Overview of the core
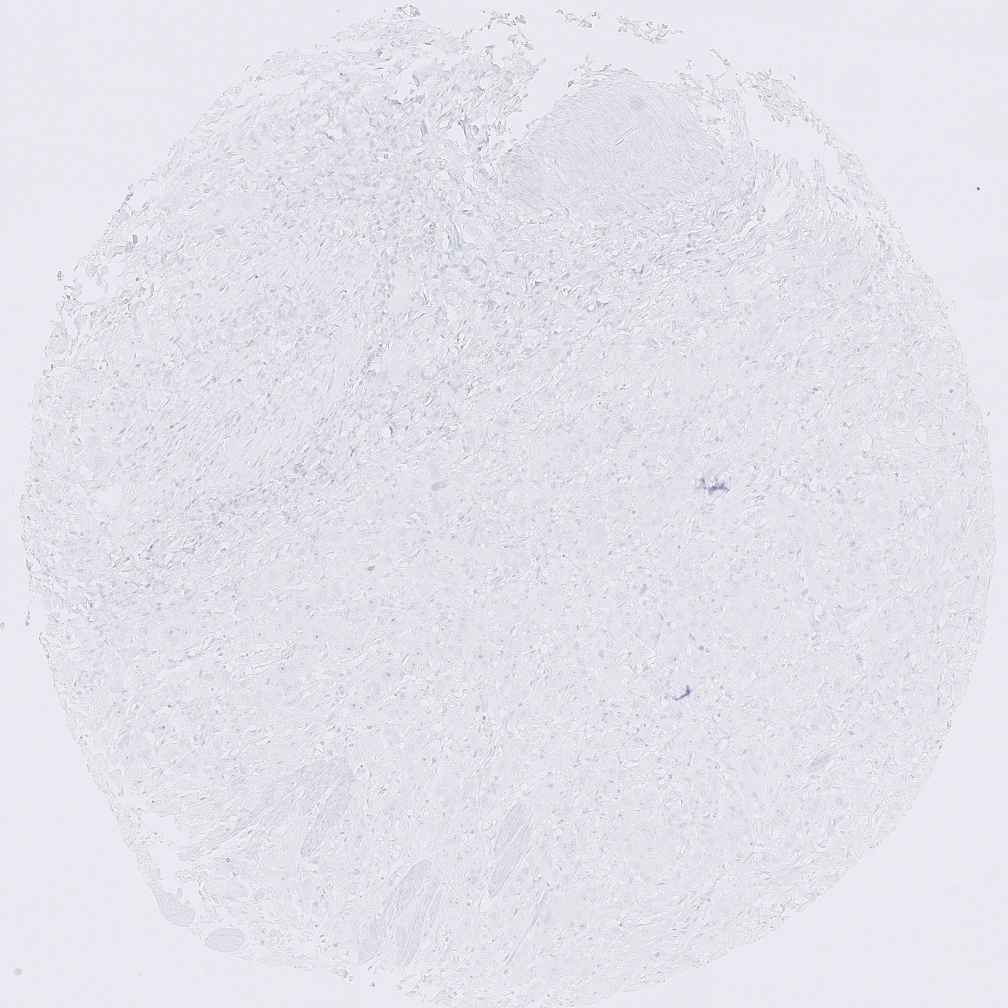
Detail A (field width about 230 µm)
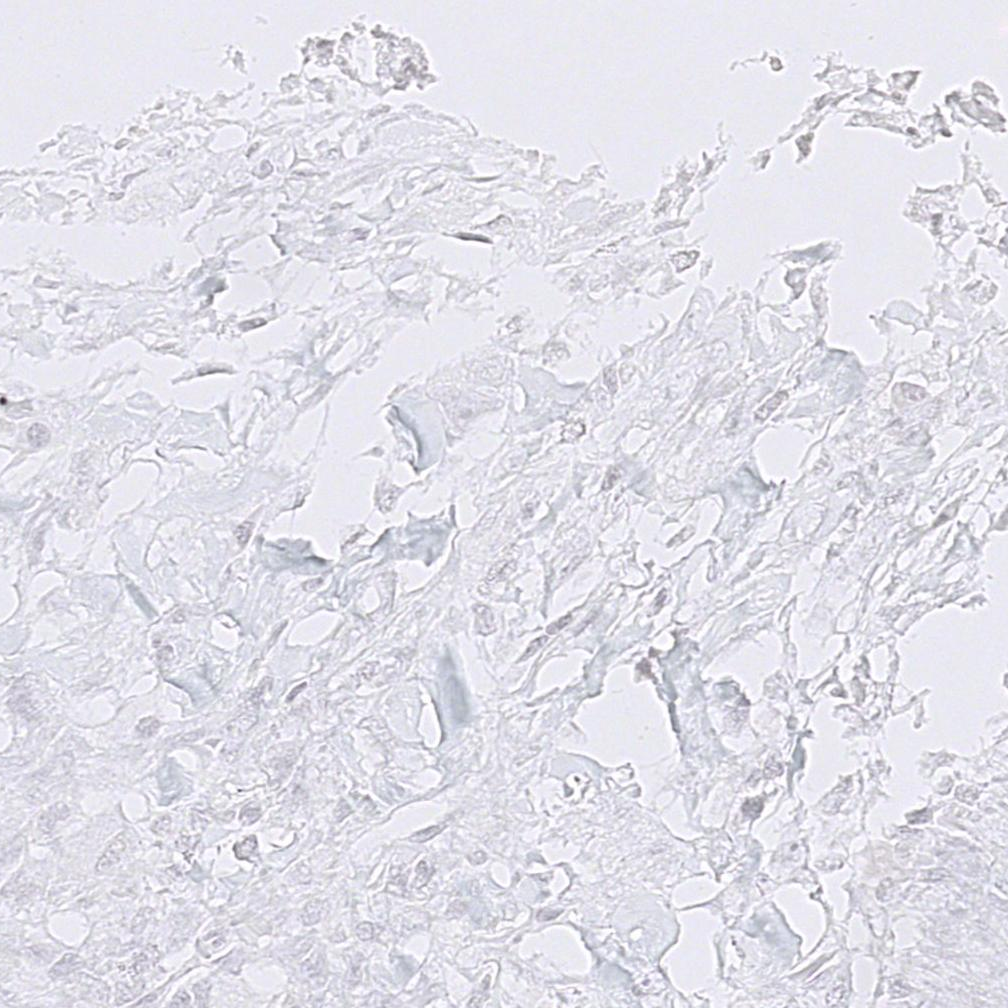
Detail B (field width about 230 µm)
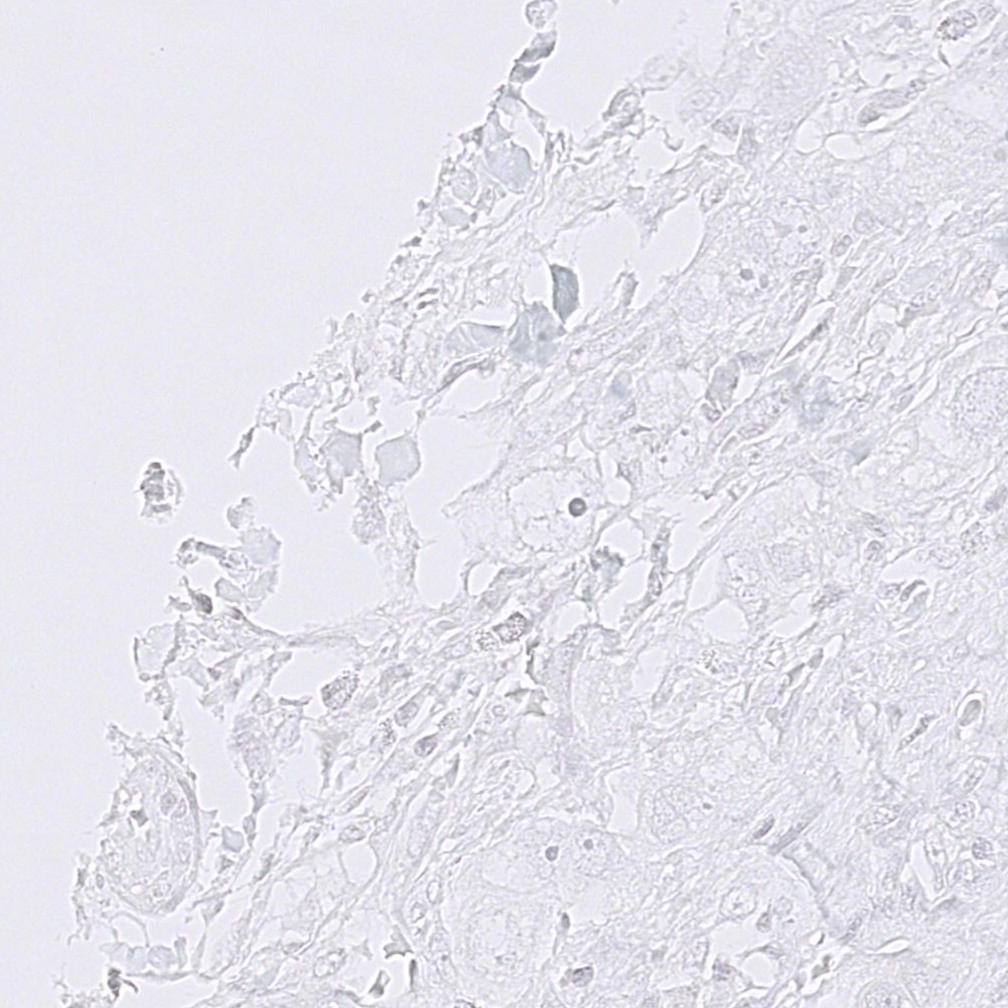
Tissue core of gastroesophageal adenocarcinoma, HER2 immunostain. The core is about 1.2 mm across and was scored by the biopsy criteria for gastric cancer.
HER2 score: 0
Interpretation: negative